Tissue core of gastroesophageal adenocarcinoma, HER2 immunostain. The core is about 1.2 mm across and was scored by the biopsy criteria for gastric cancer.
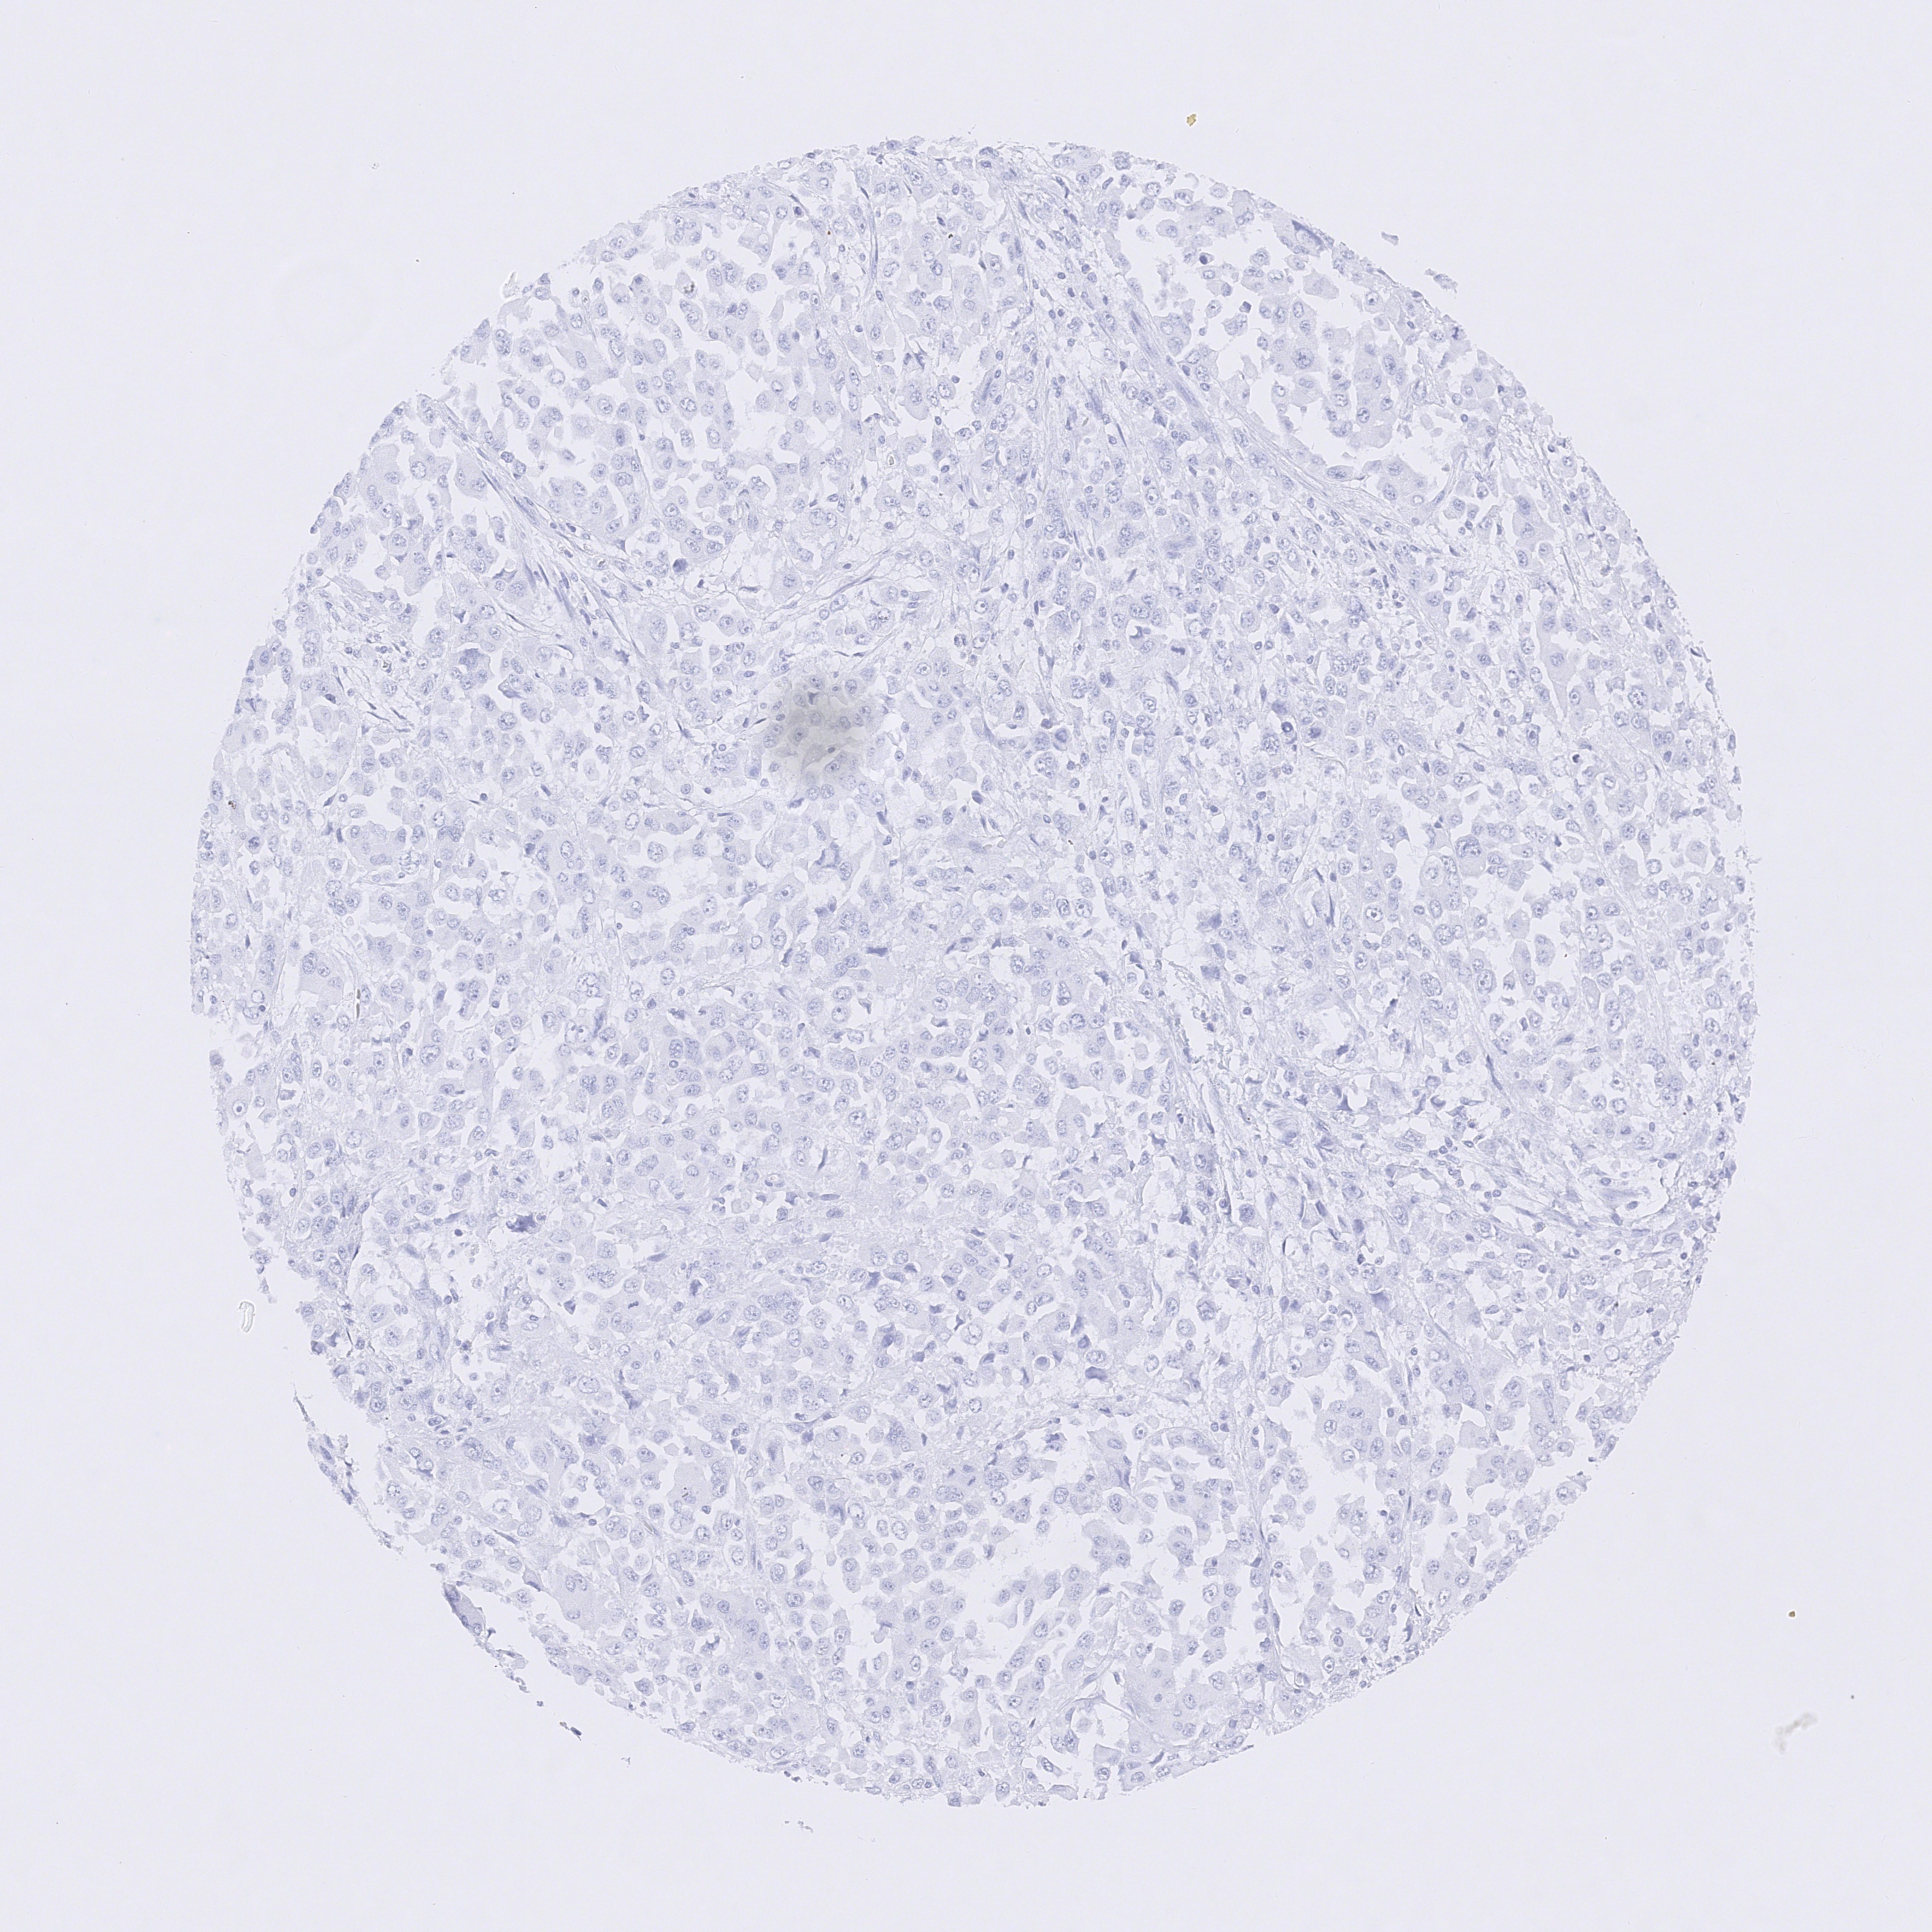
HER2 score: 0, negative. This score means no membrane staining, or staining in fewer than 5 tumor cells.